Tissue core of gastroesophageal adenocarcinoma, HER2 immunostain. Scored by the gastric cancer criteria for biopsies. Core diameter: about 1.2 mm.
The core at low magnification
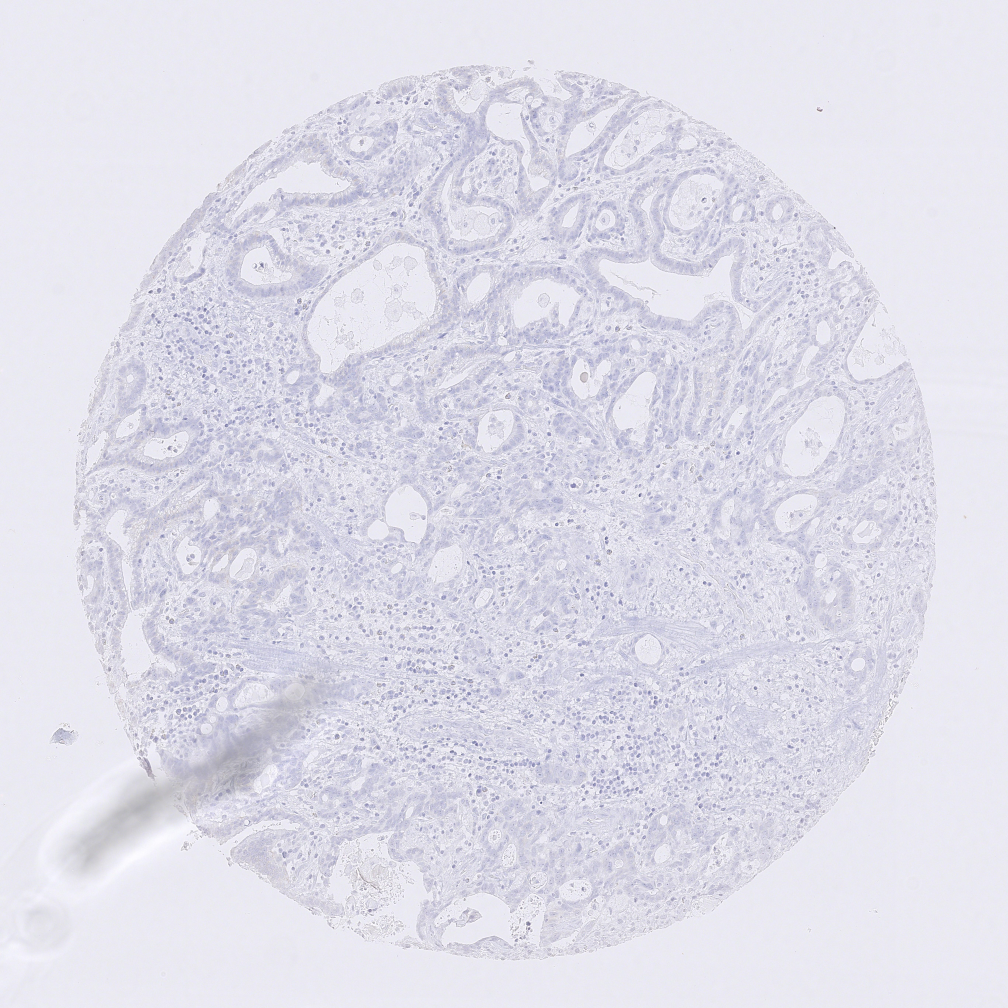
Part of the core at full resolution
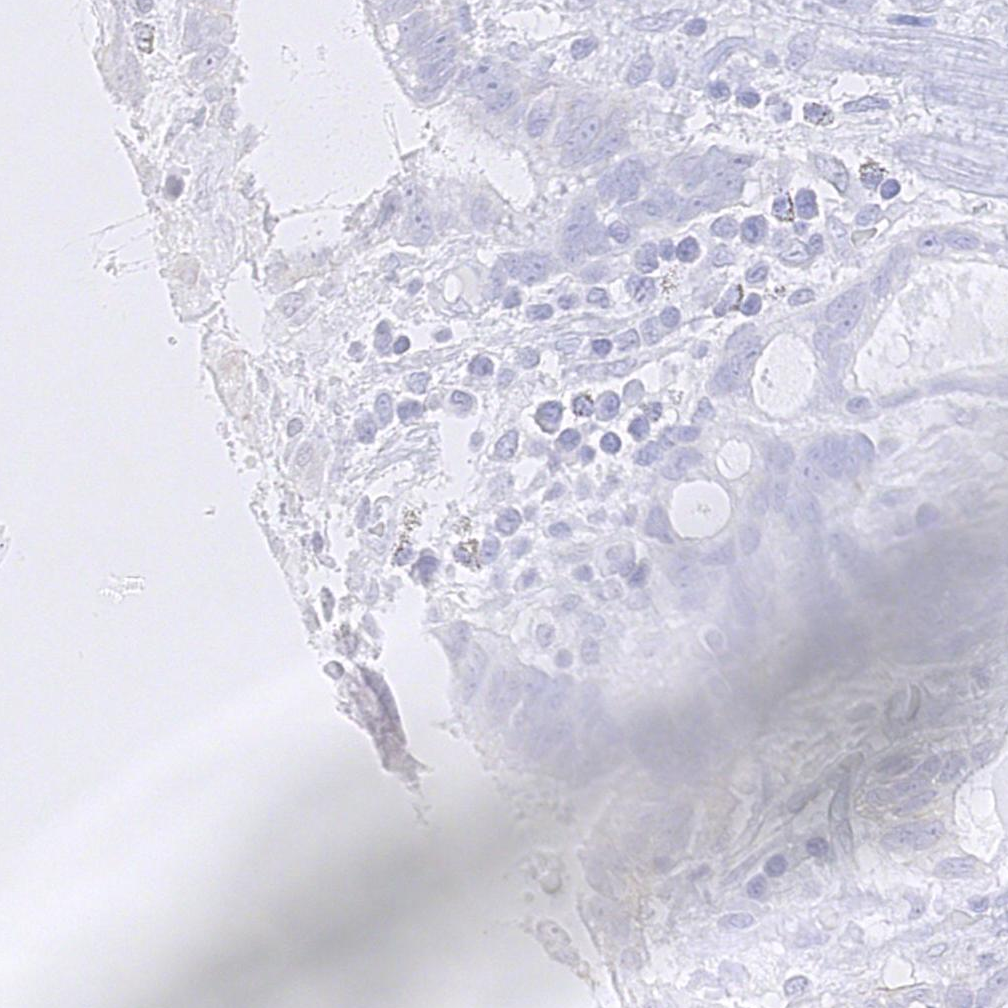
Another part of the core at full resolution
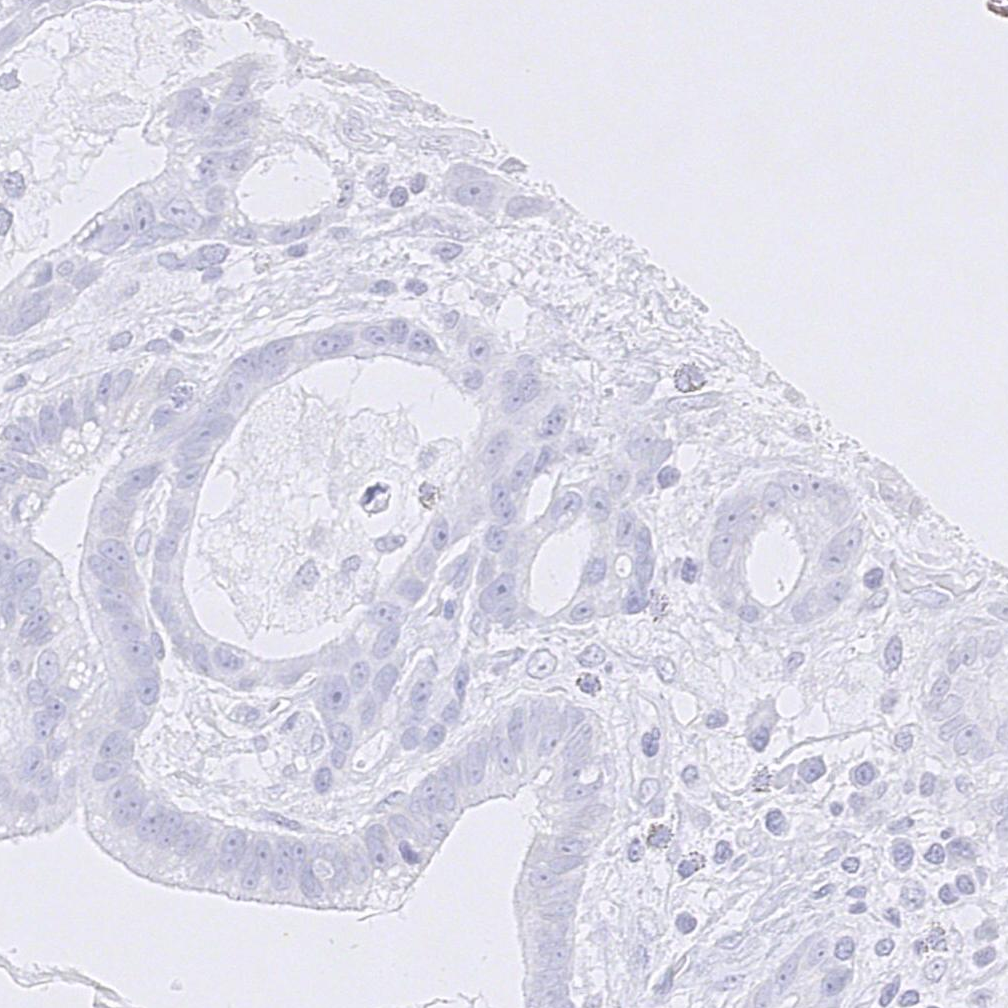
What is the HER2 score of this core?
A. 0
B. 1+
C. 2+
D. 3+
A. 0